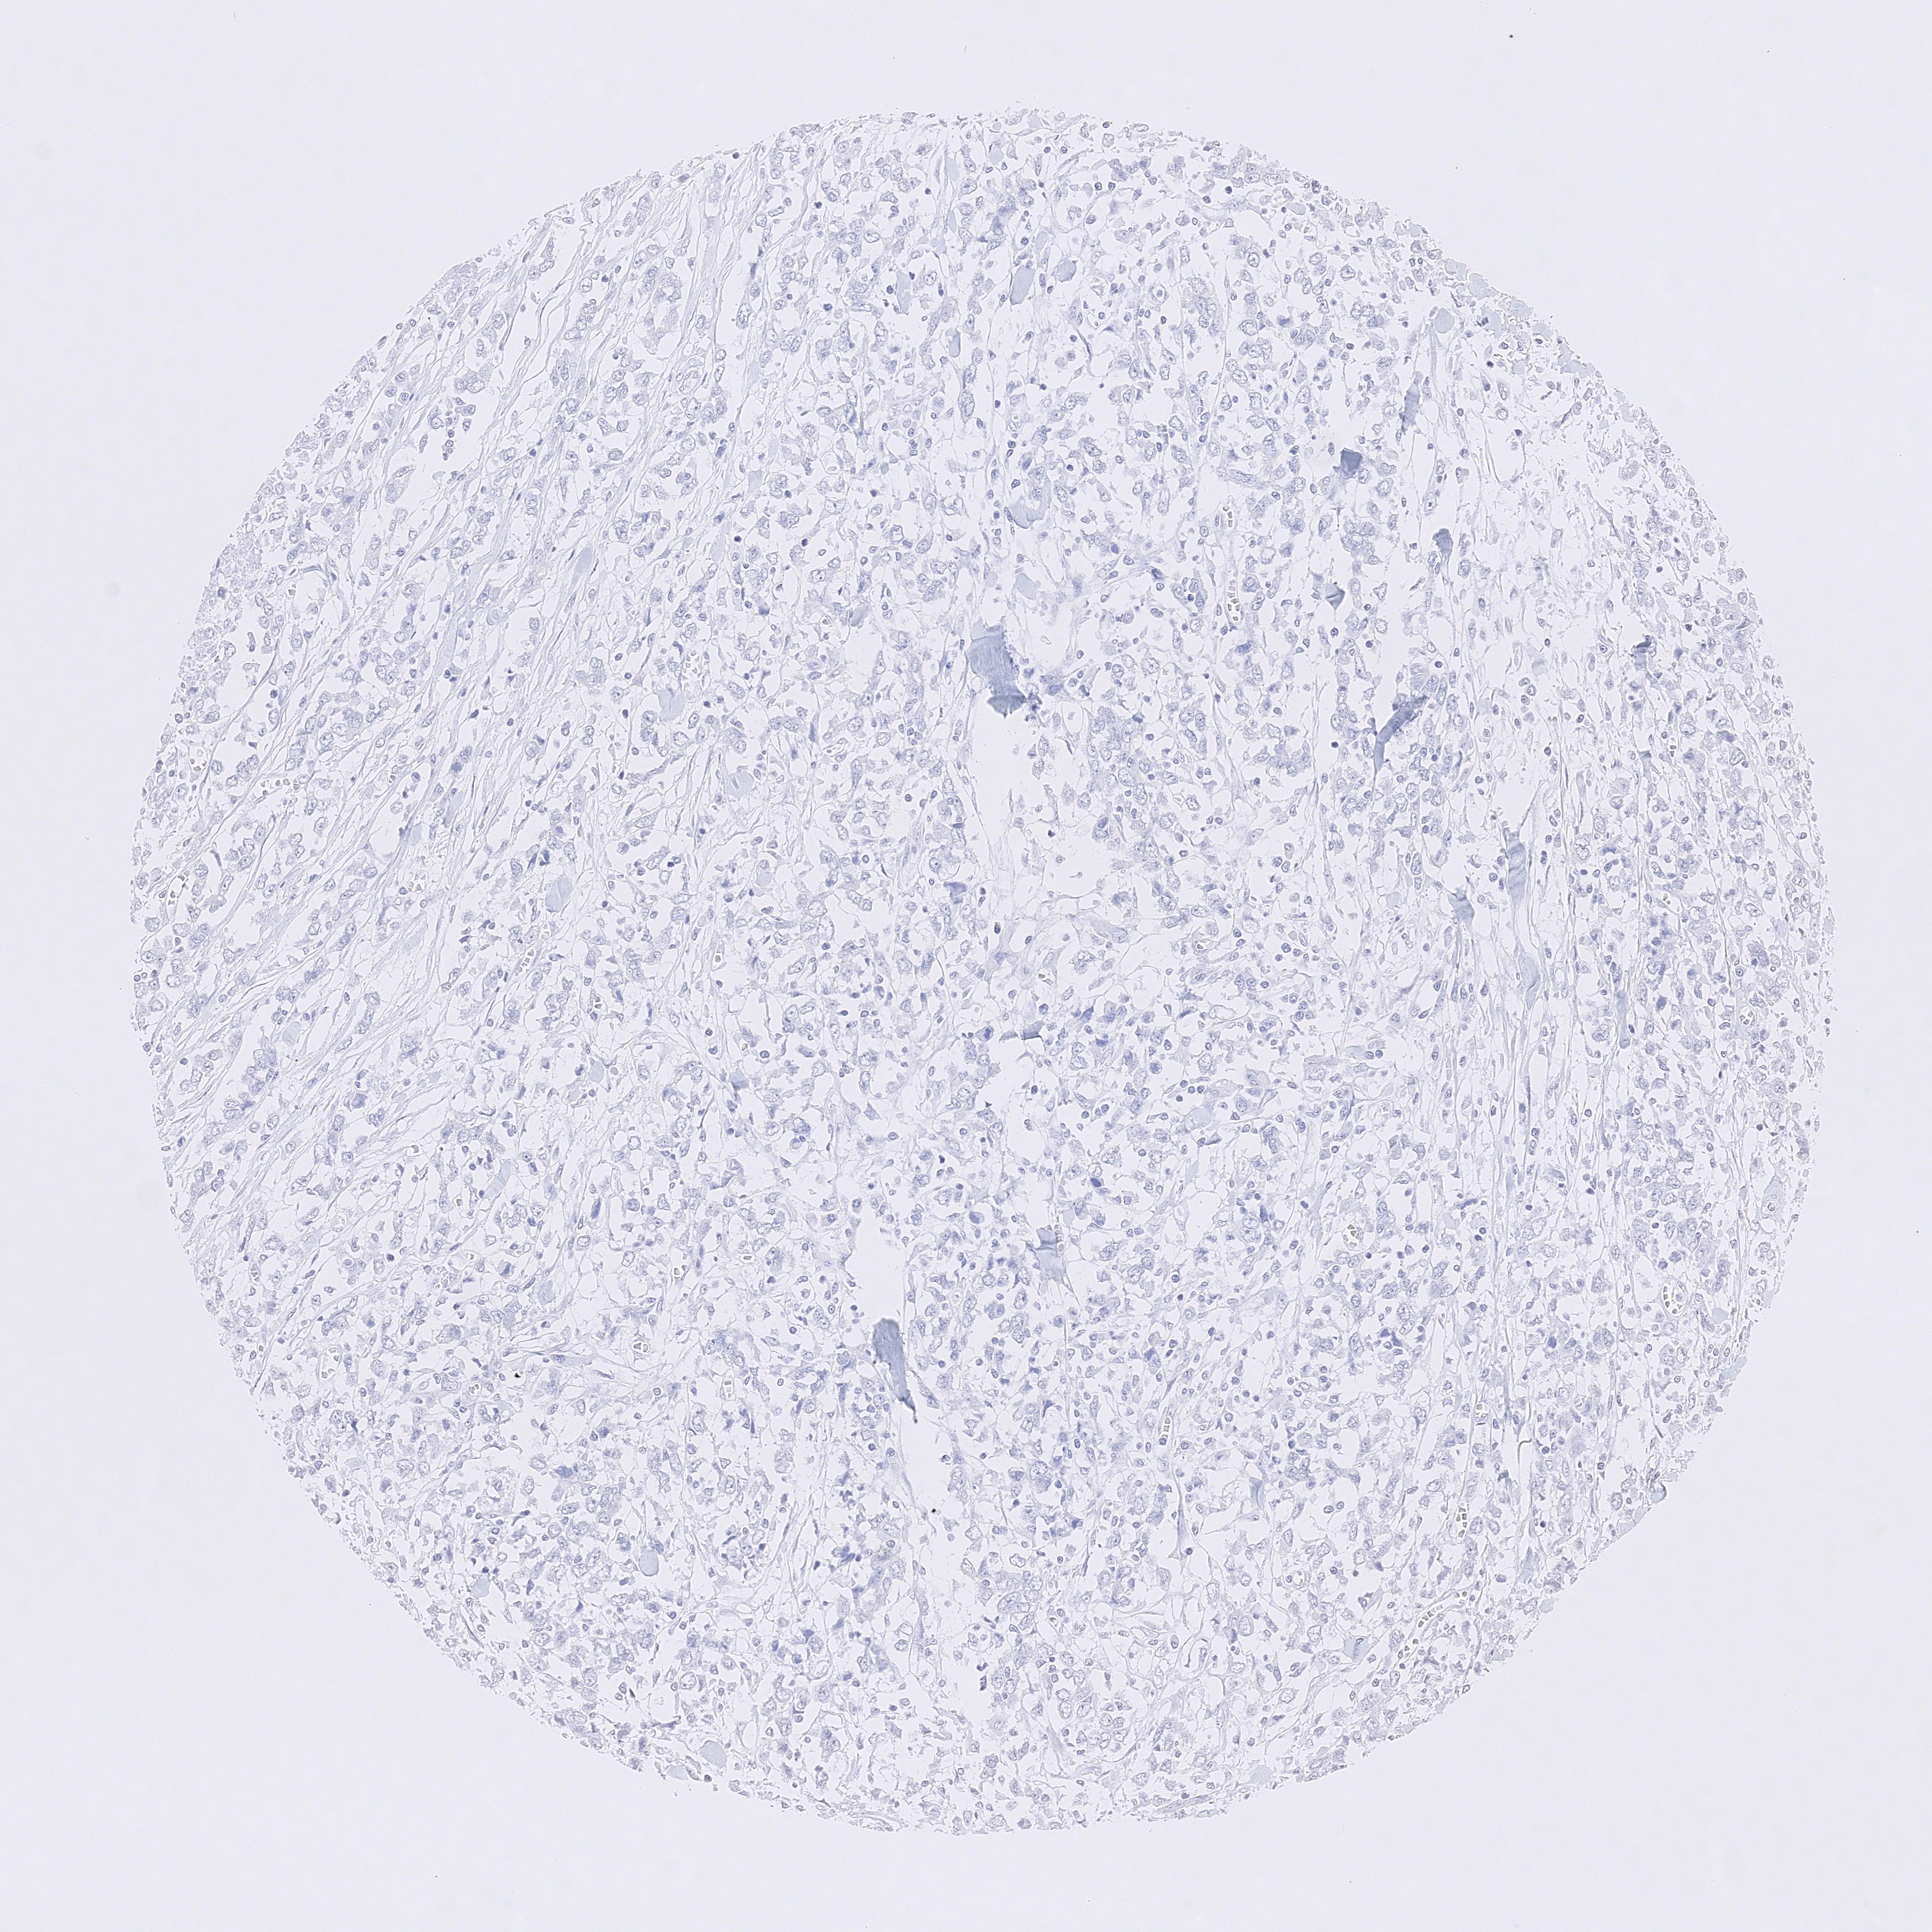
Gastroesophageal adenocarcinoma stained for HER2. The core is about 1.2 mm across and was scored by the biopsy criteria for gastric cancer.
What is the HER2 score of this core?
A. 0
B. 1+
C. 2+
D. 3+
A. 0